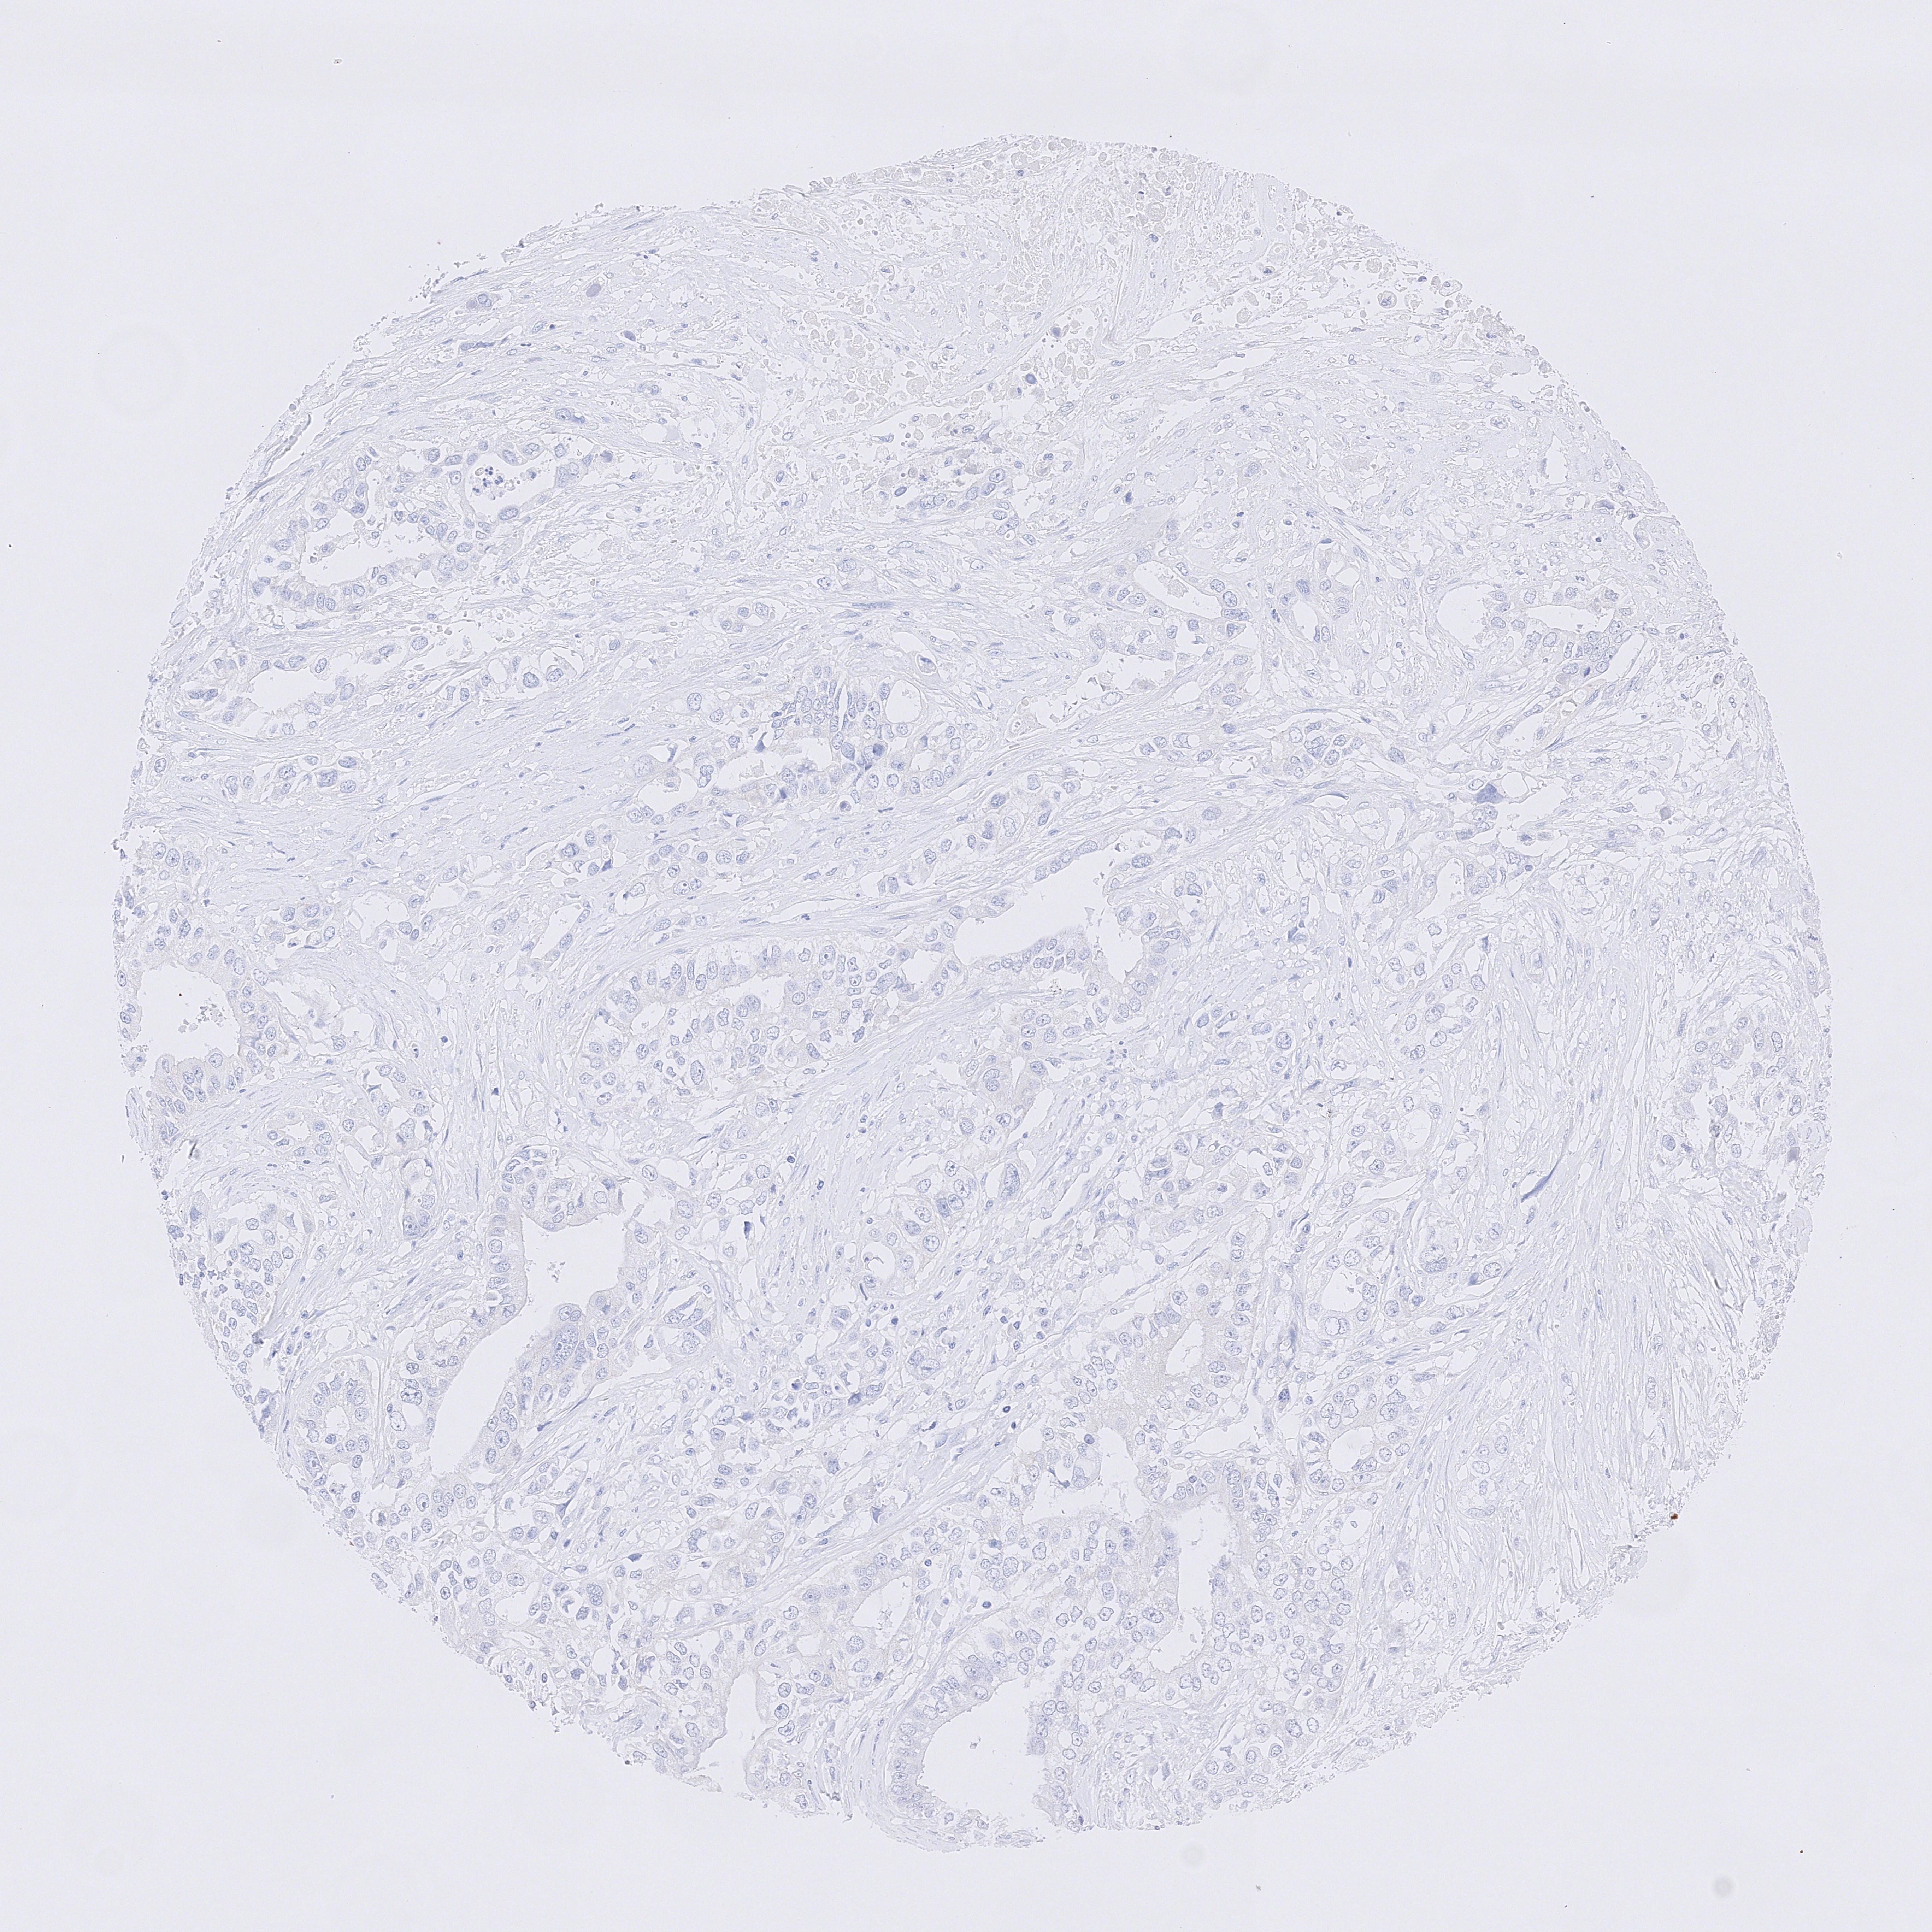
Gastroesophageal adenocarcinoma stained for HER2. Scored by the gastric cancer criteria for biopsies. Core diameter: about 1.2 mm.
This core's HER2 status is negative.